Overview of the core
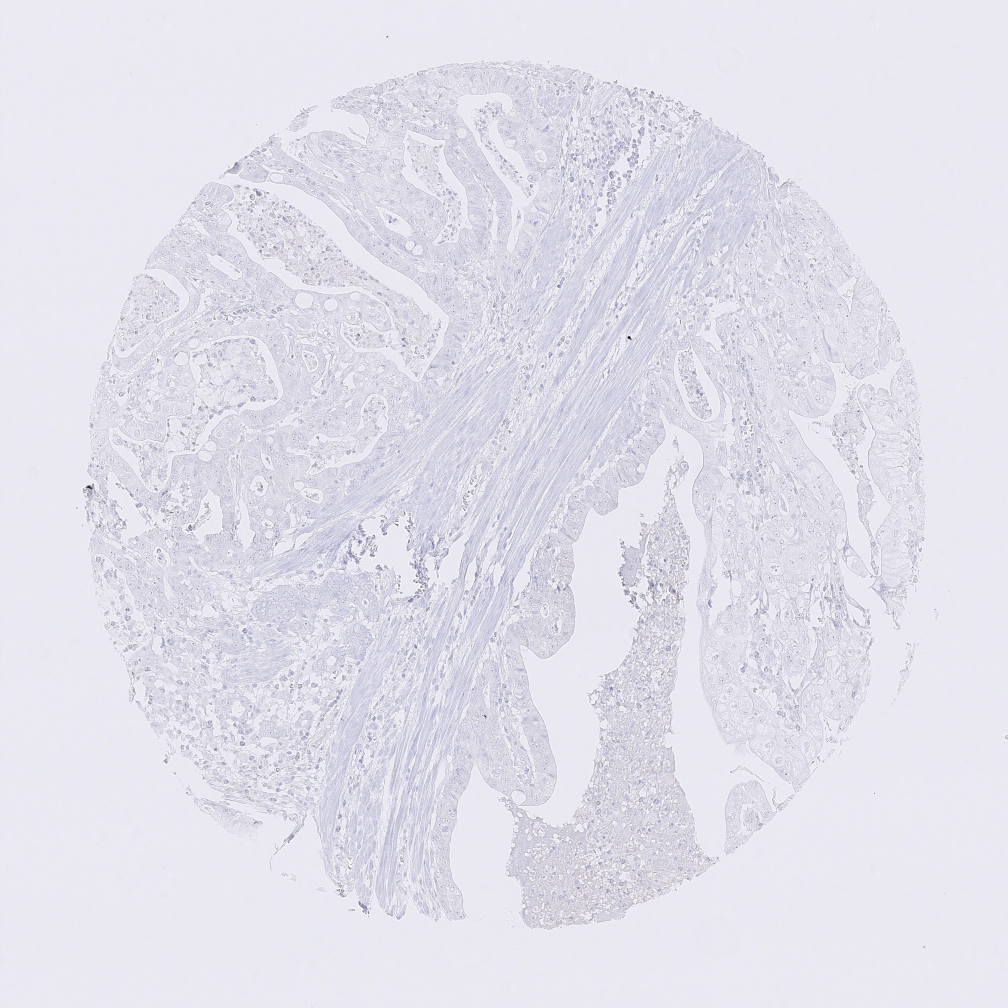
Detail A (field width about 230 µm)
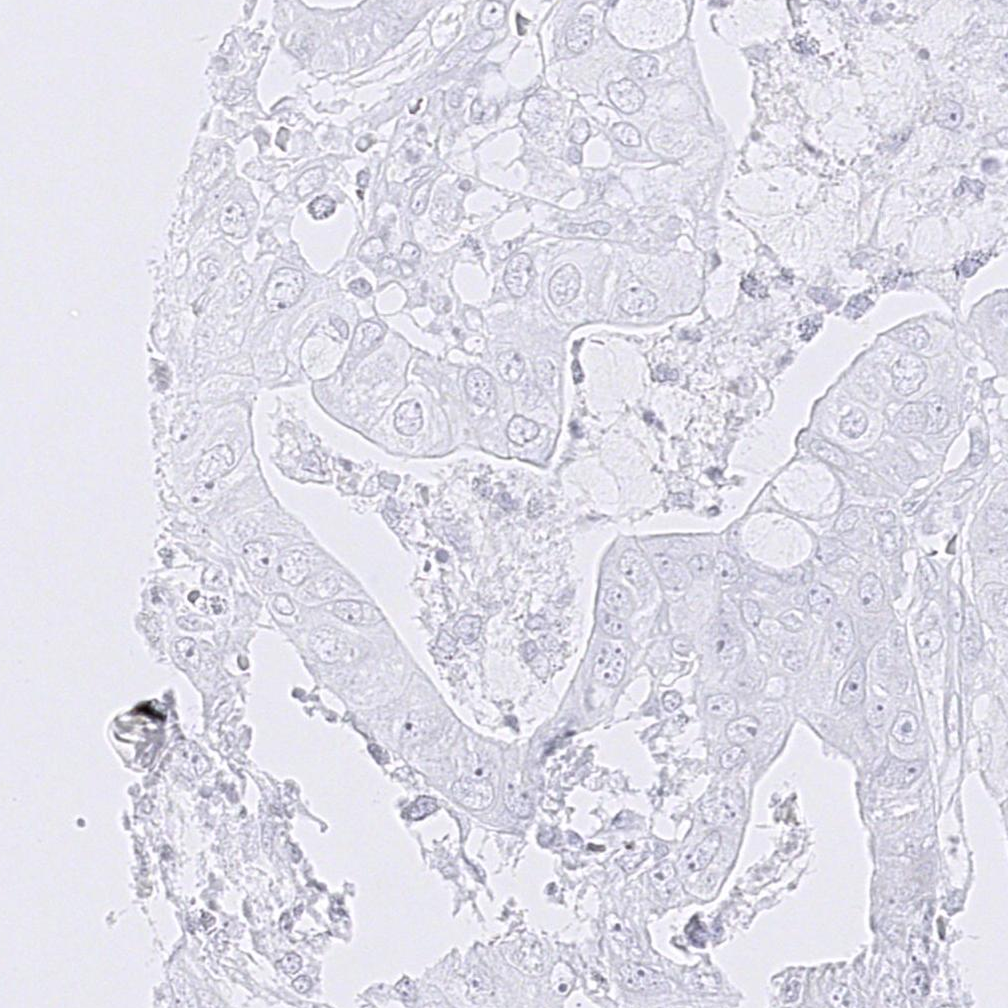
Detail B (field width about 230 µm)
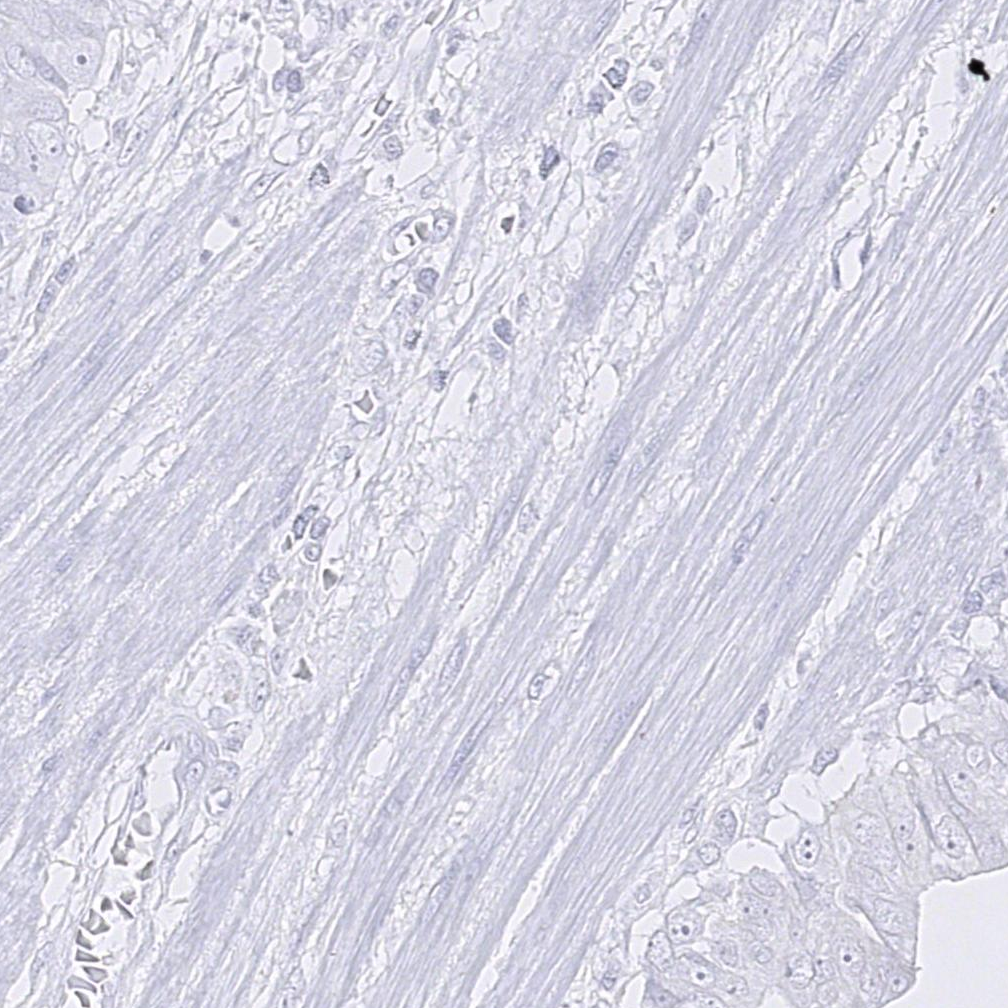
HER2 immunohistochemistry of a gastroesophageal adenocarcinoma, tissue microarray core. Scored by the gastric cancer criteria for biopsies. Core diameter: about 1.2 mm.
HER2 score: 0
Interpretation: negative